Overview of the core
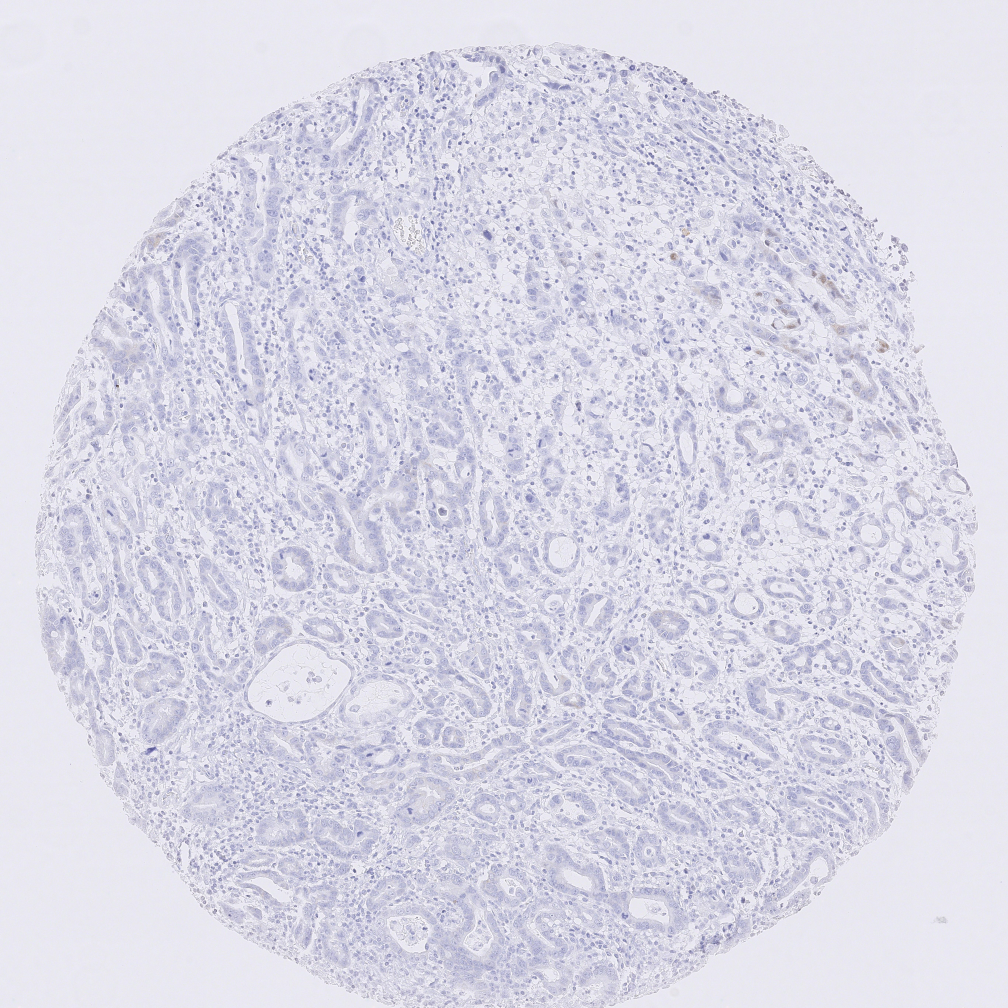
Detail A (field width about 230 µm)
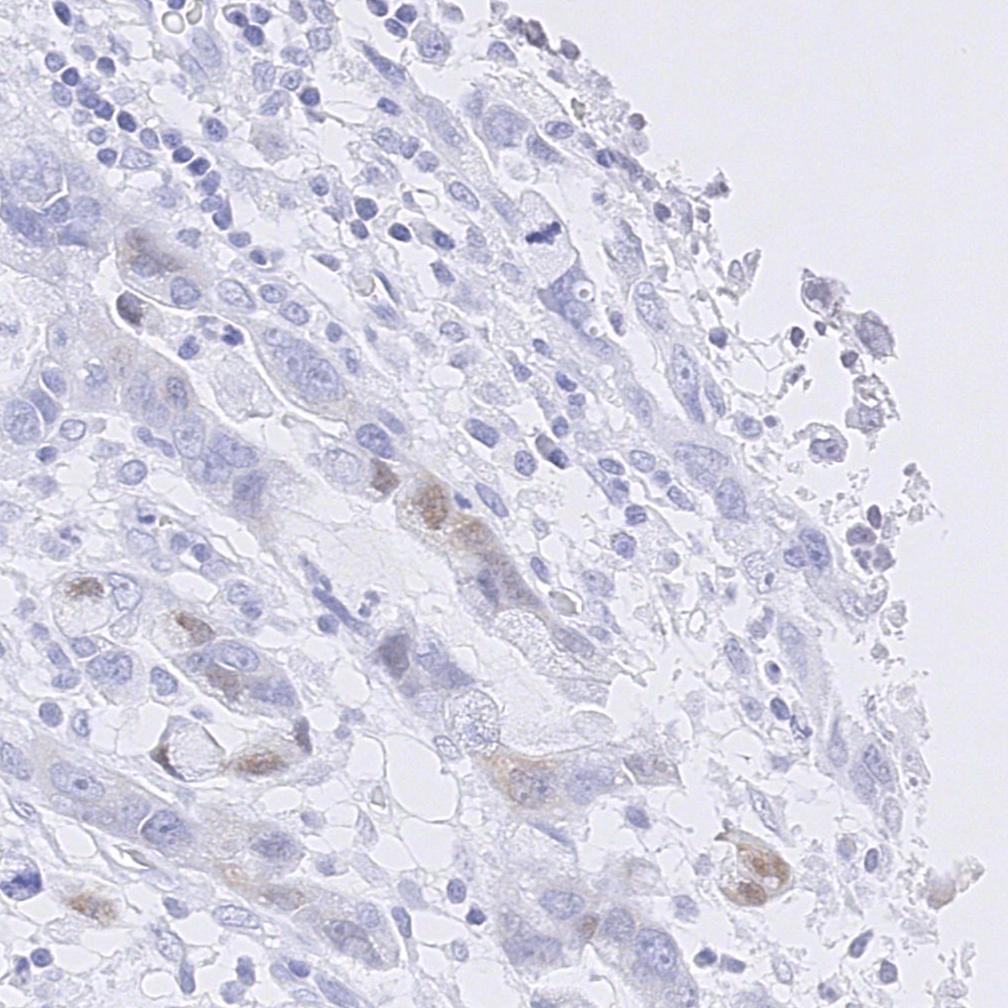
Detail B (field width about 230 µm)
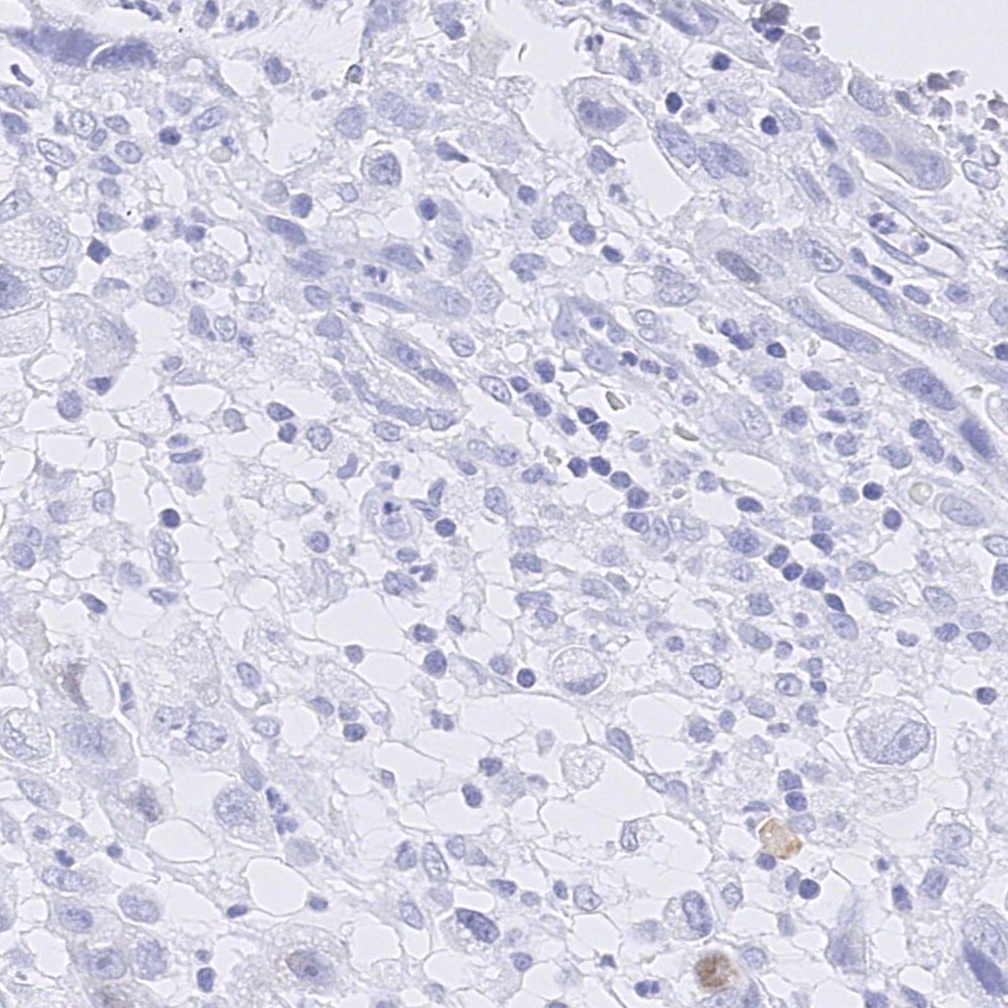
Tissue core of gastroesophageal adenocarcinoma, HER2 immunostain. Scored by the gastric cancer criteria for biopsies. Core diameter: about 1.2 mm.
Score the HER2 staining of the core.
Score 0, which is negative.